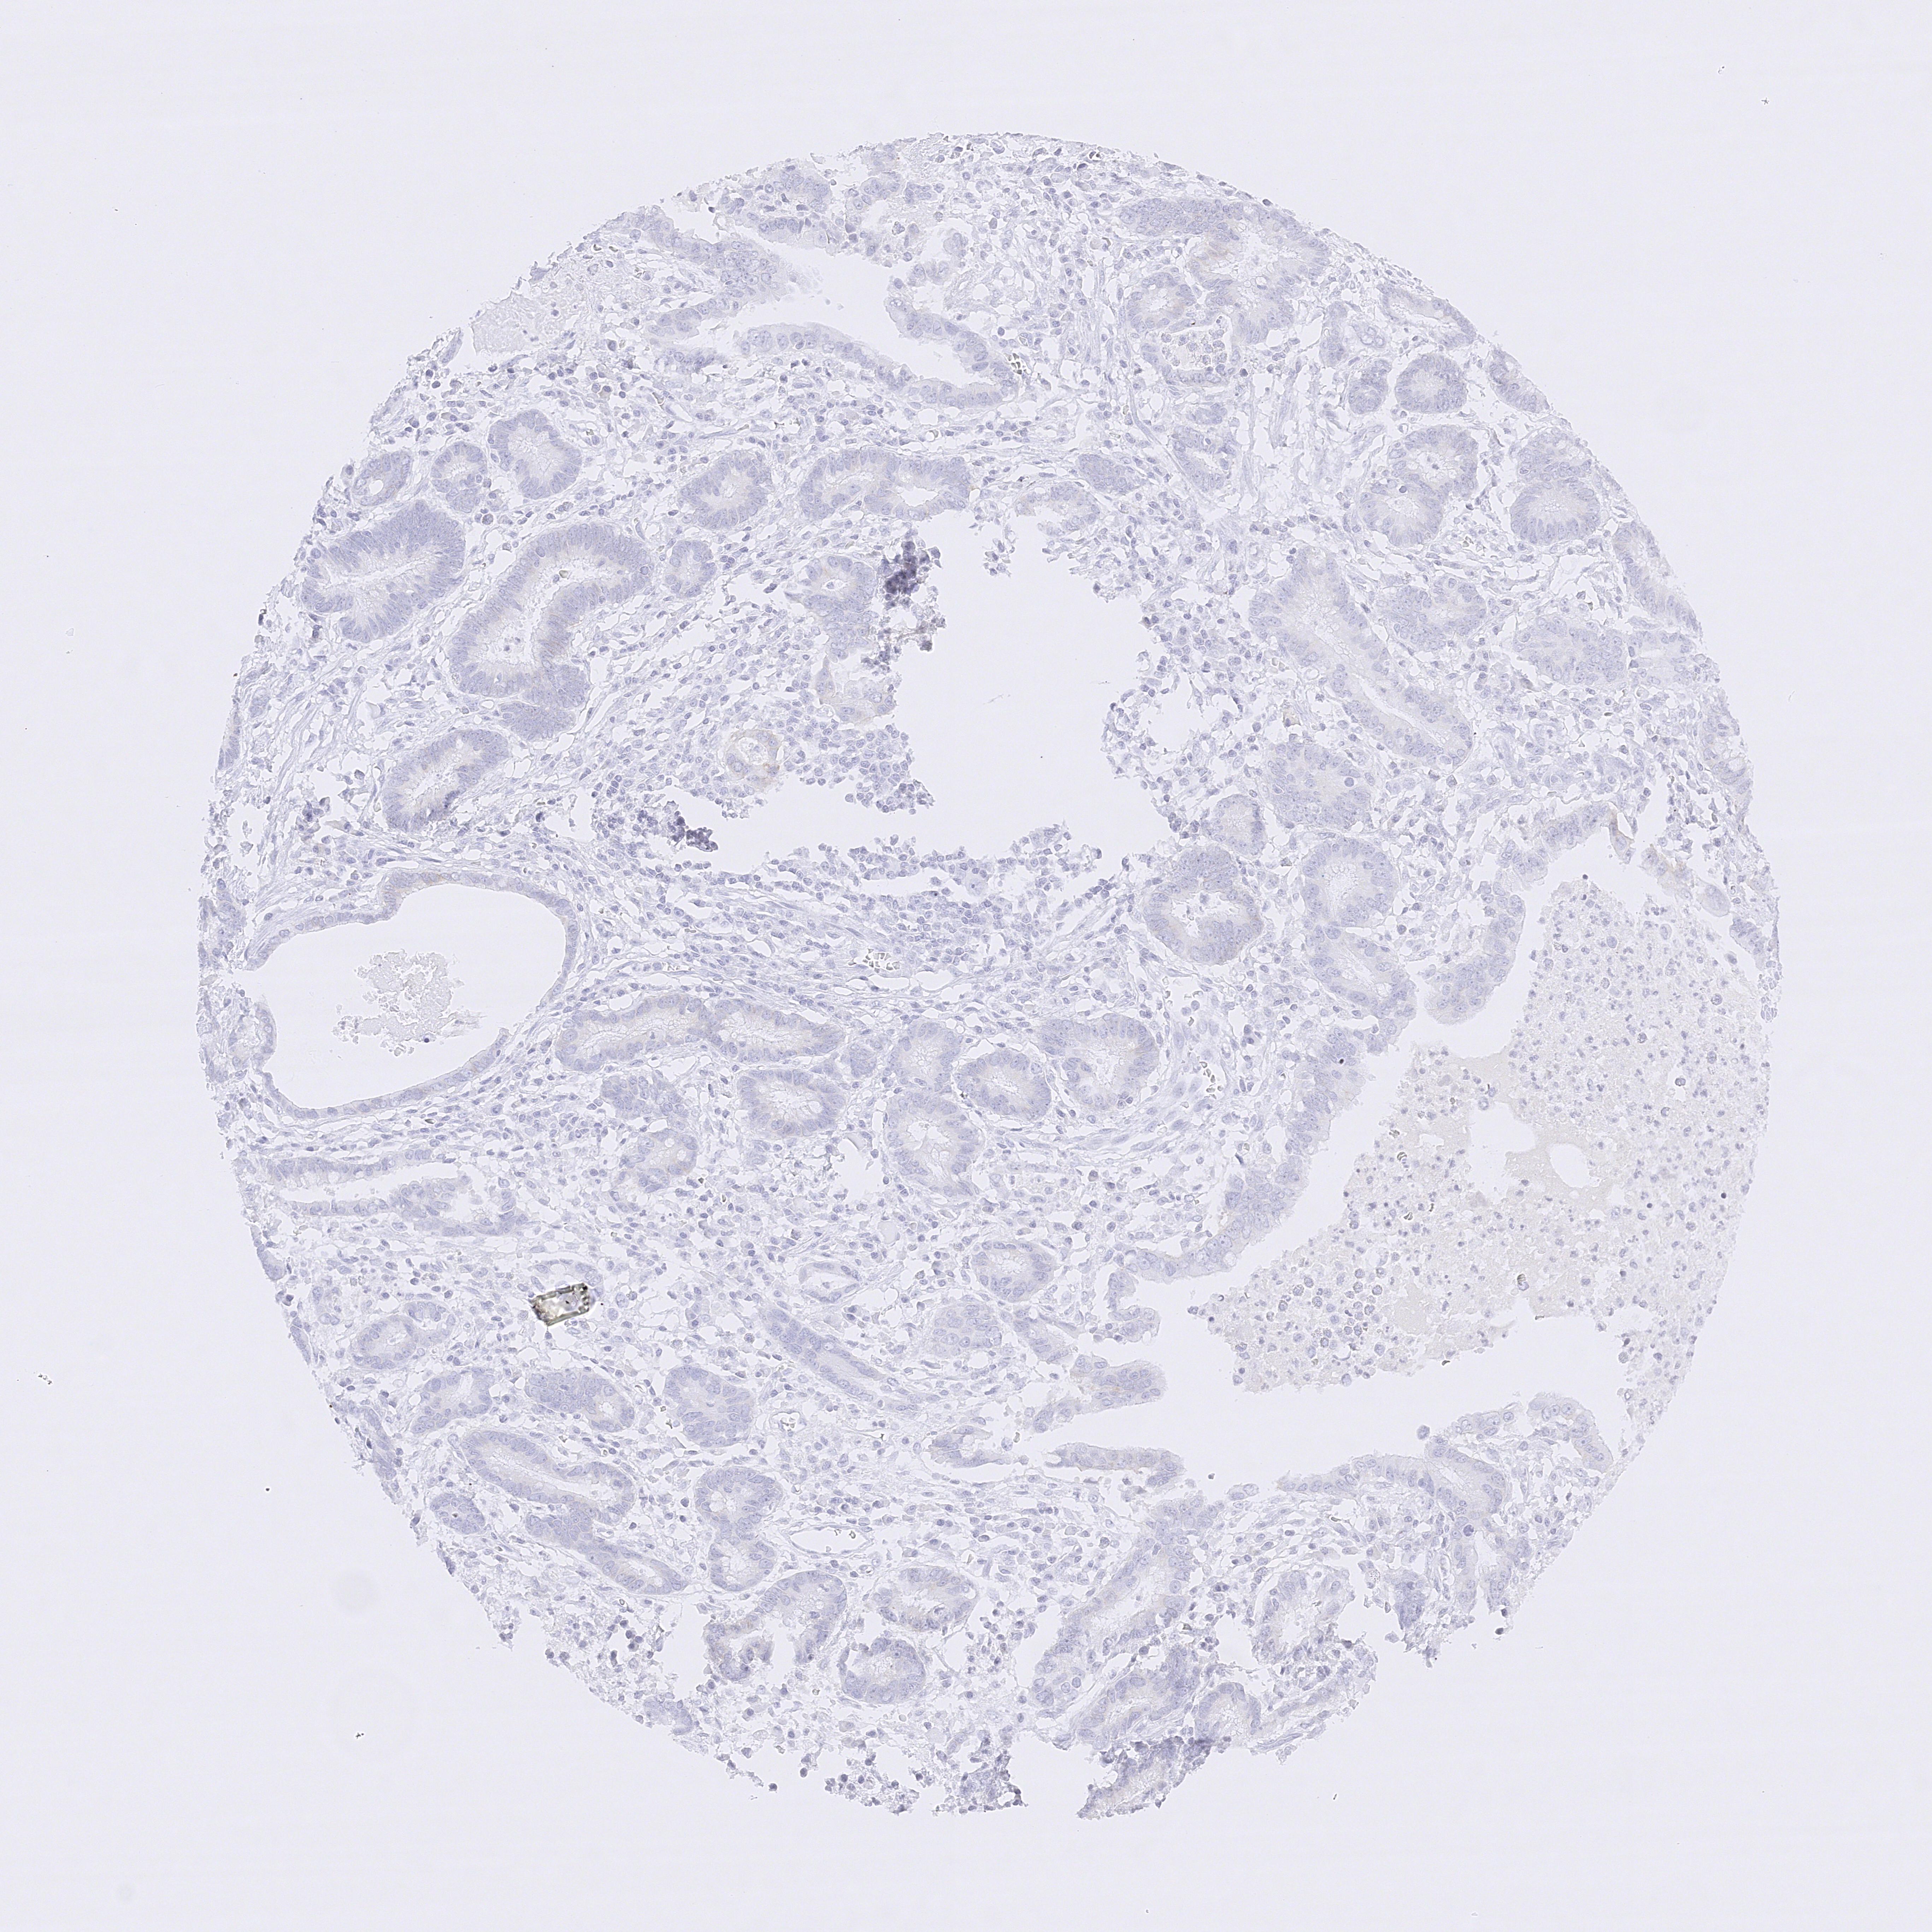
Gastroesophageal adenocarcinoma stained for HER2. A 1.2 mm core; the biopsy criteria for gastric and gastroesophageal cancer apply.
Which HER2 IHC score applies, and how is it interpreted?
HER2 score 0, defined as no group of 5 or more tumor cells with membrane staining. The result is negative.